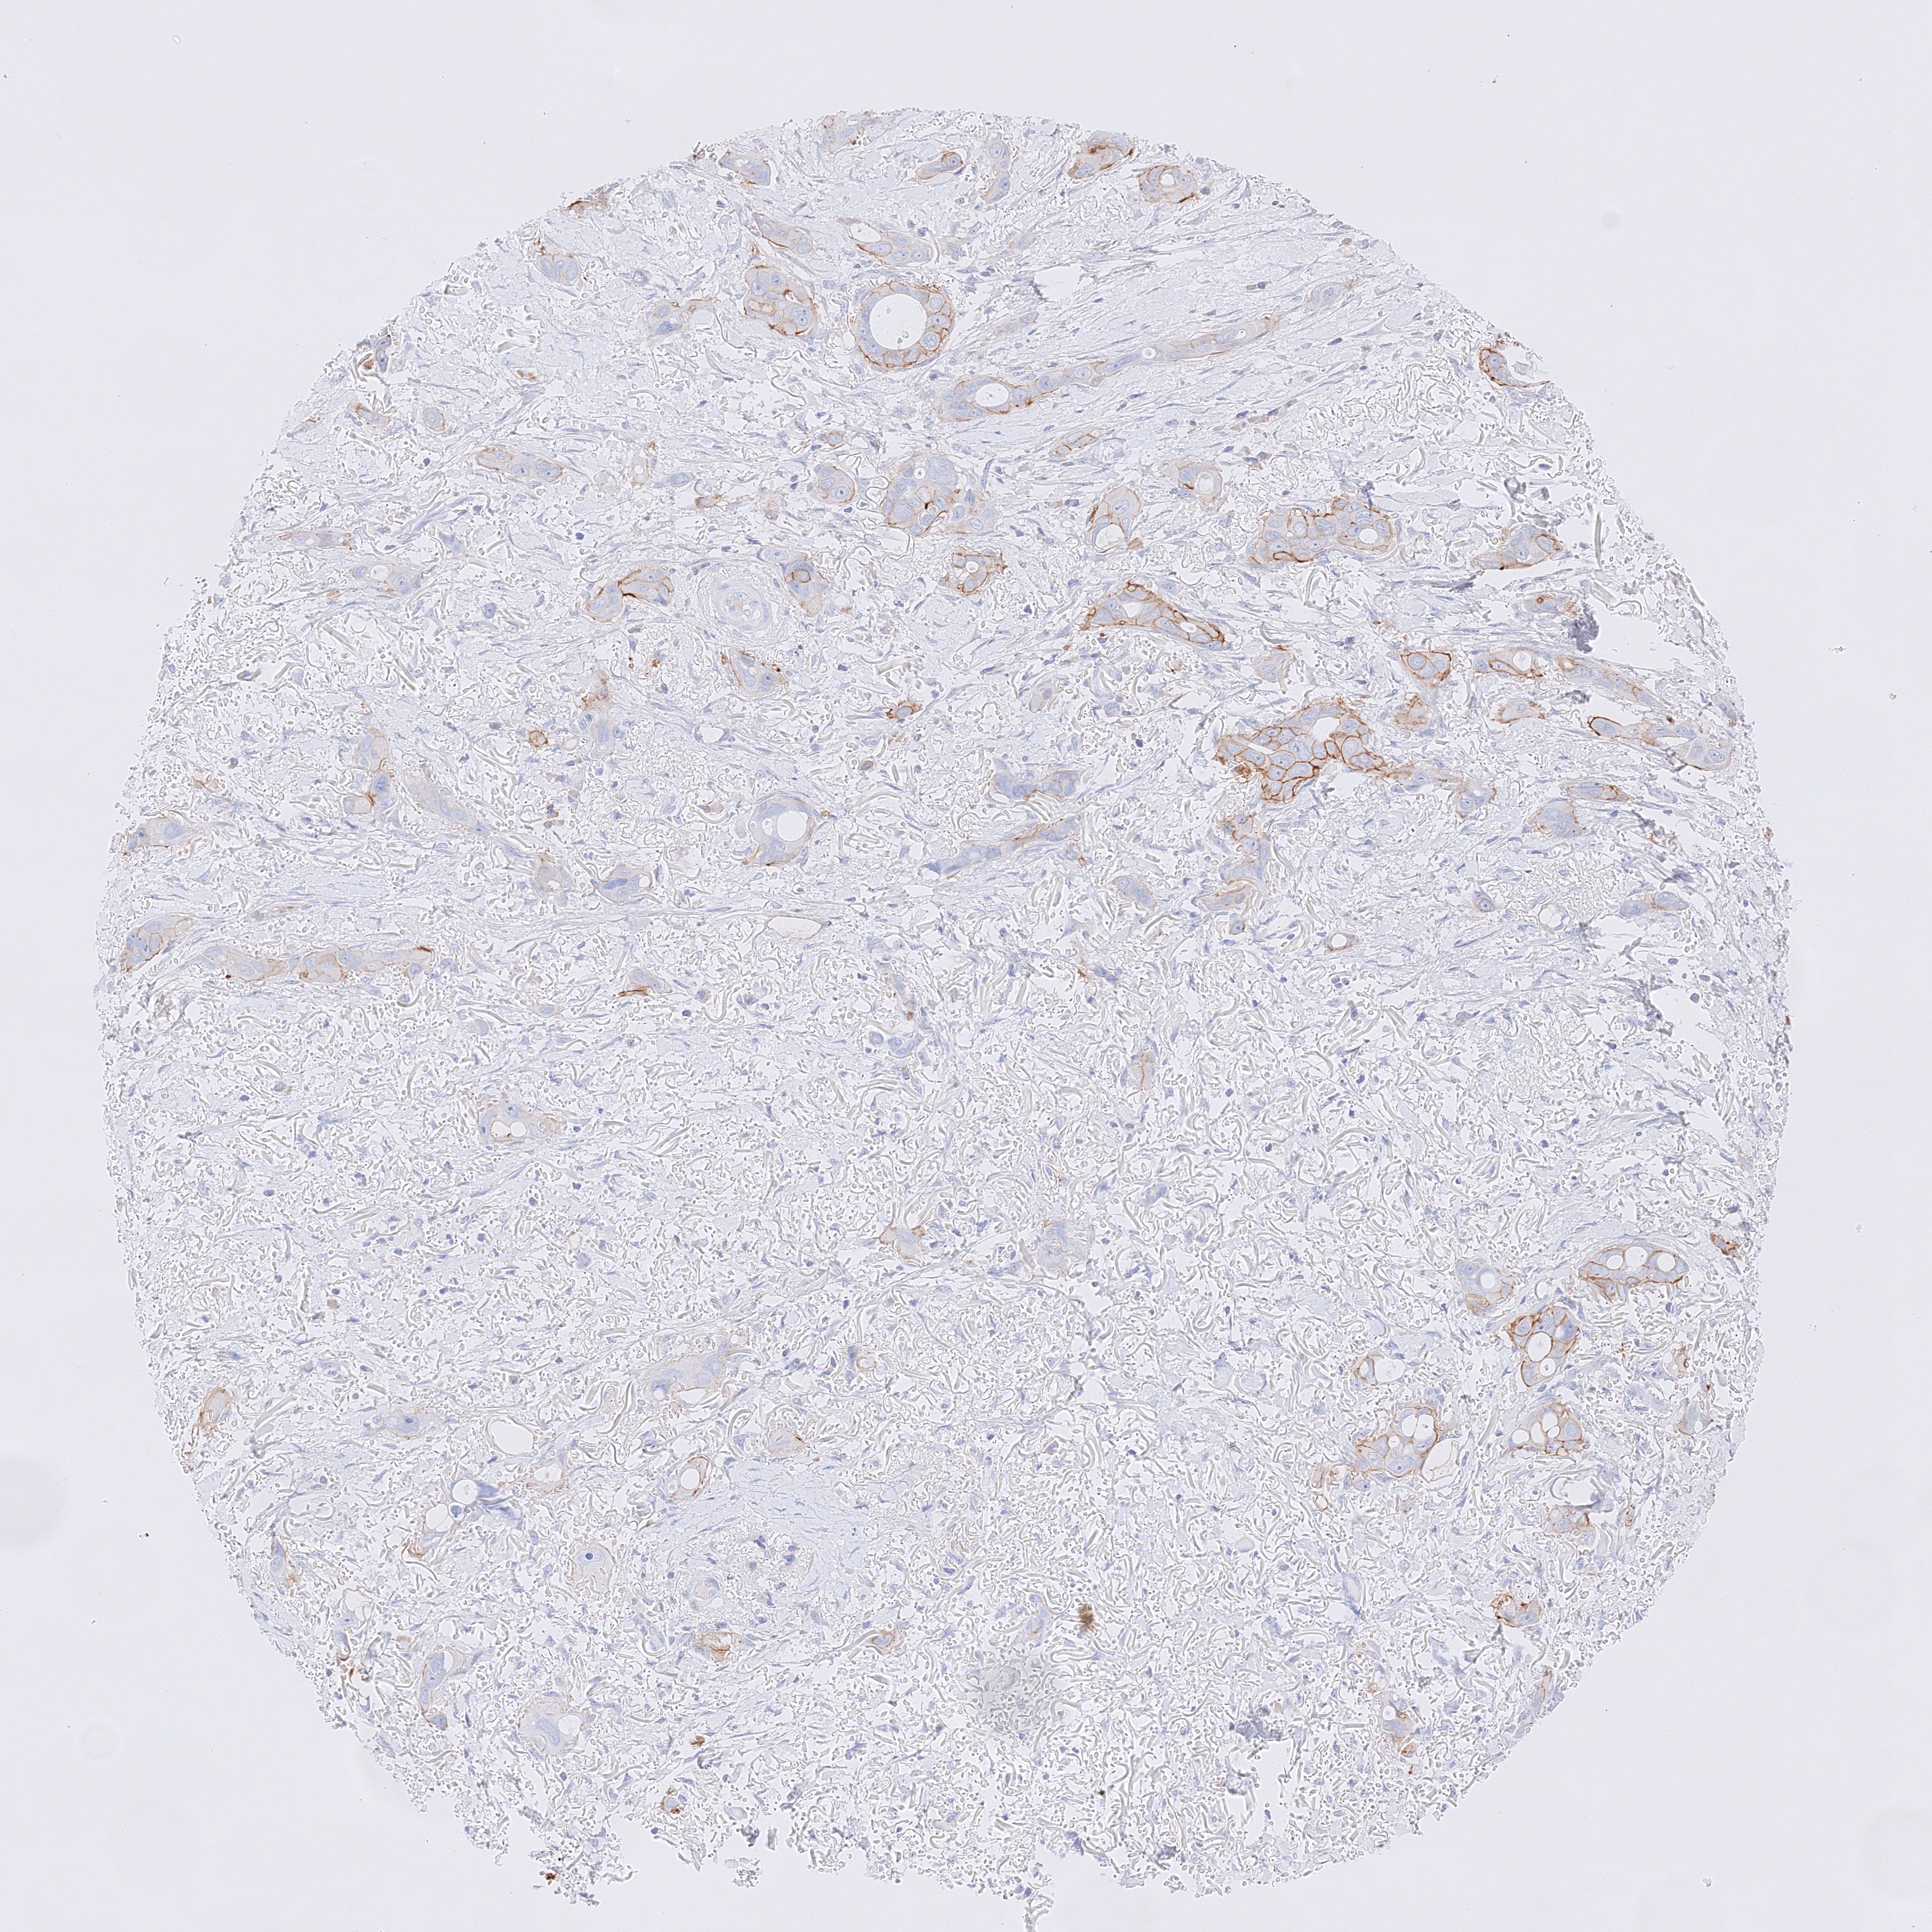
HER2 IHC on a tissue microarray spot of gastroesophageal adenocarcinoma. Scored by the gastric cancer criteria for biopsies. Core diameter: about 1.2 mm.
The core is HER2-negative.